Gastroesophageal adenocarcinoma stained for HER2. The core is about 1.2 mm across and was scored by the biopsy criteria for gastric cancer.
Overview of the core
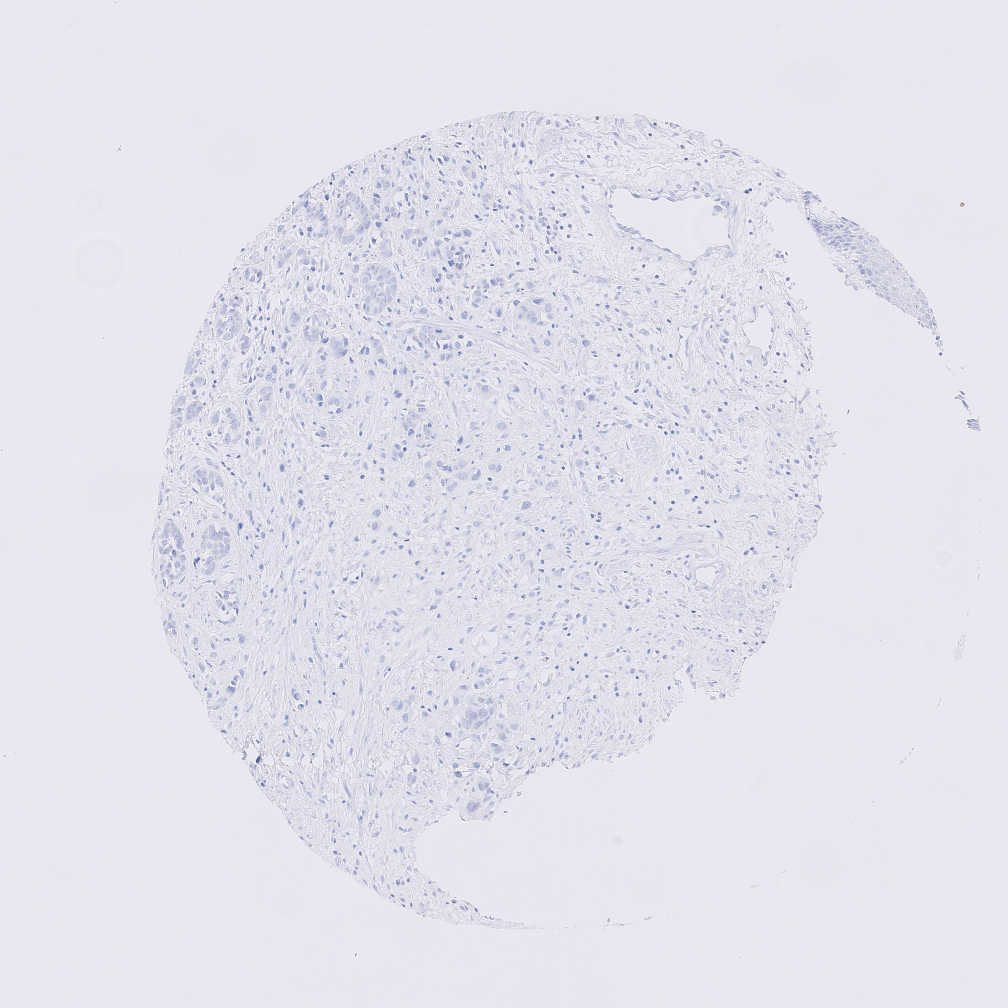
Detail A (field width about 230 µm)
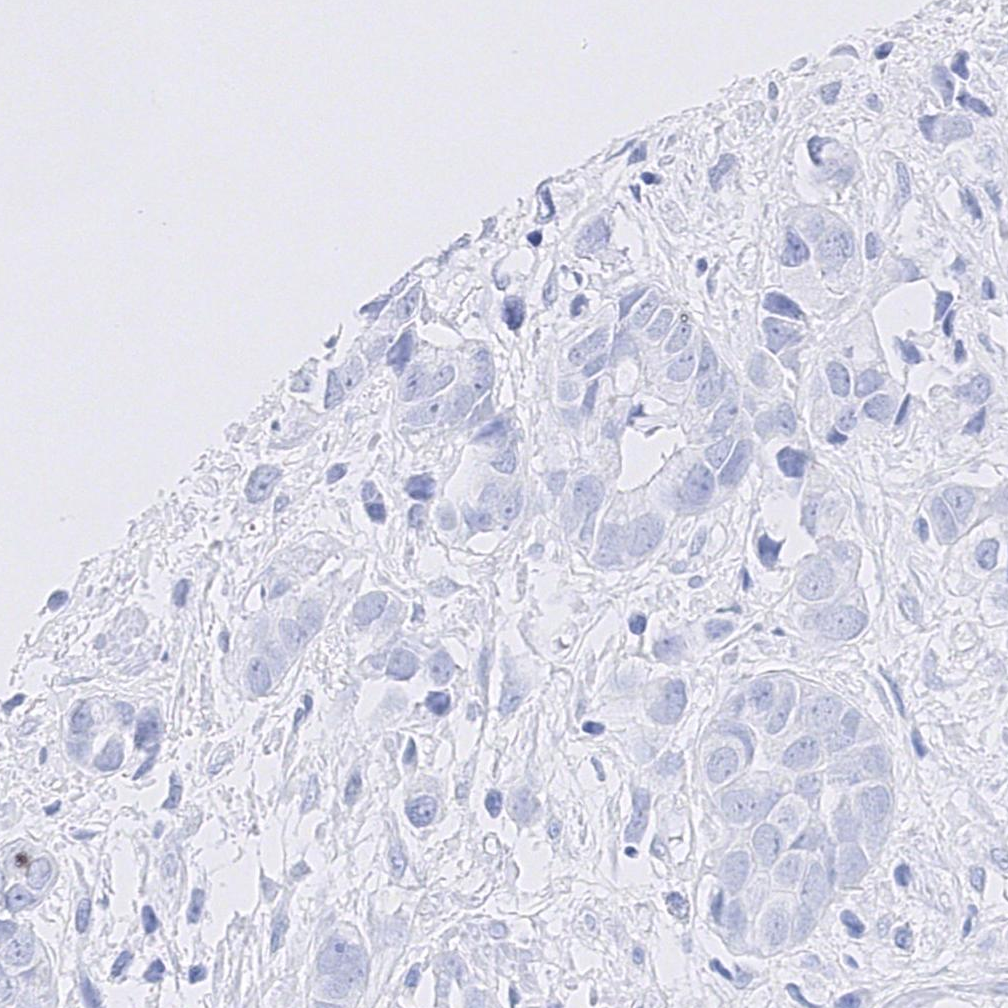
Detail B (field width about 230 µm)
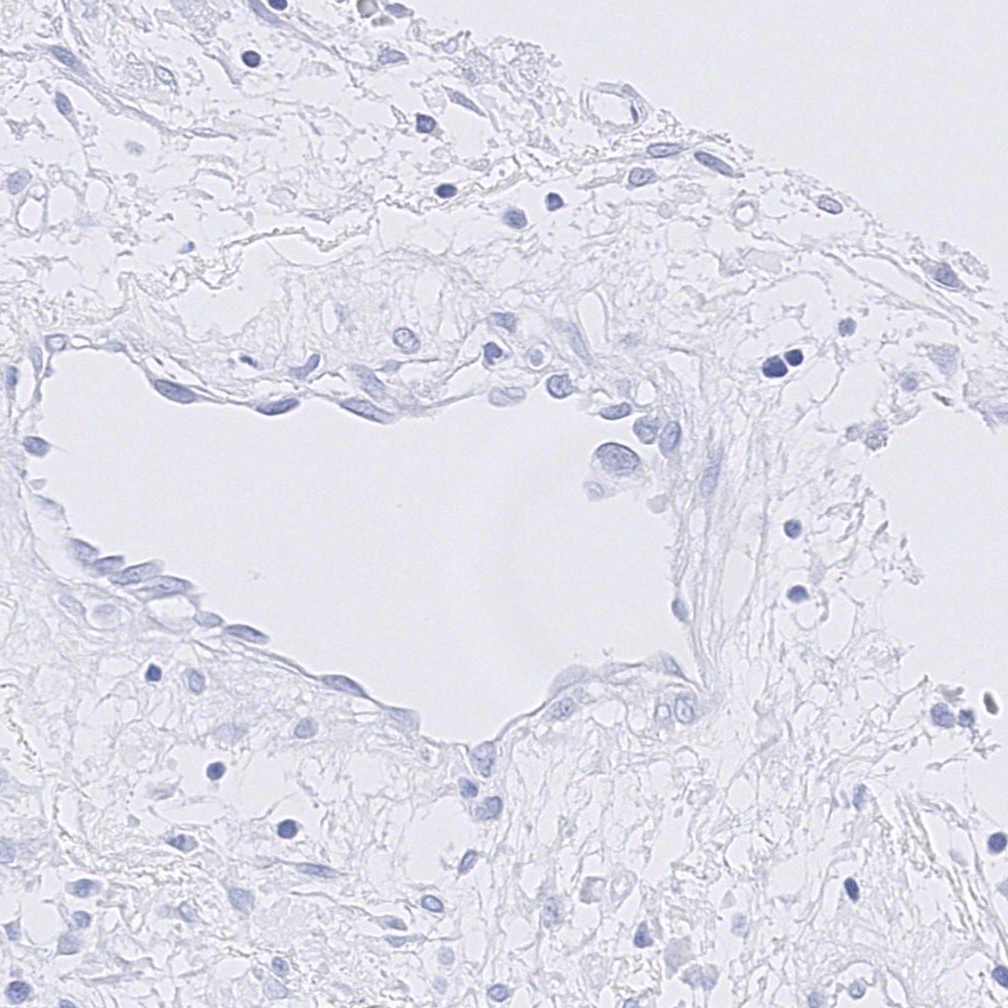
HER2 IHC score: 0
Interpretation: negative